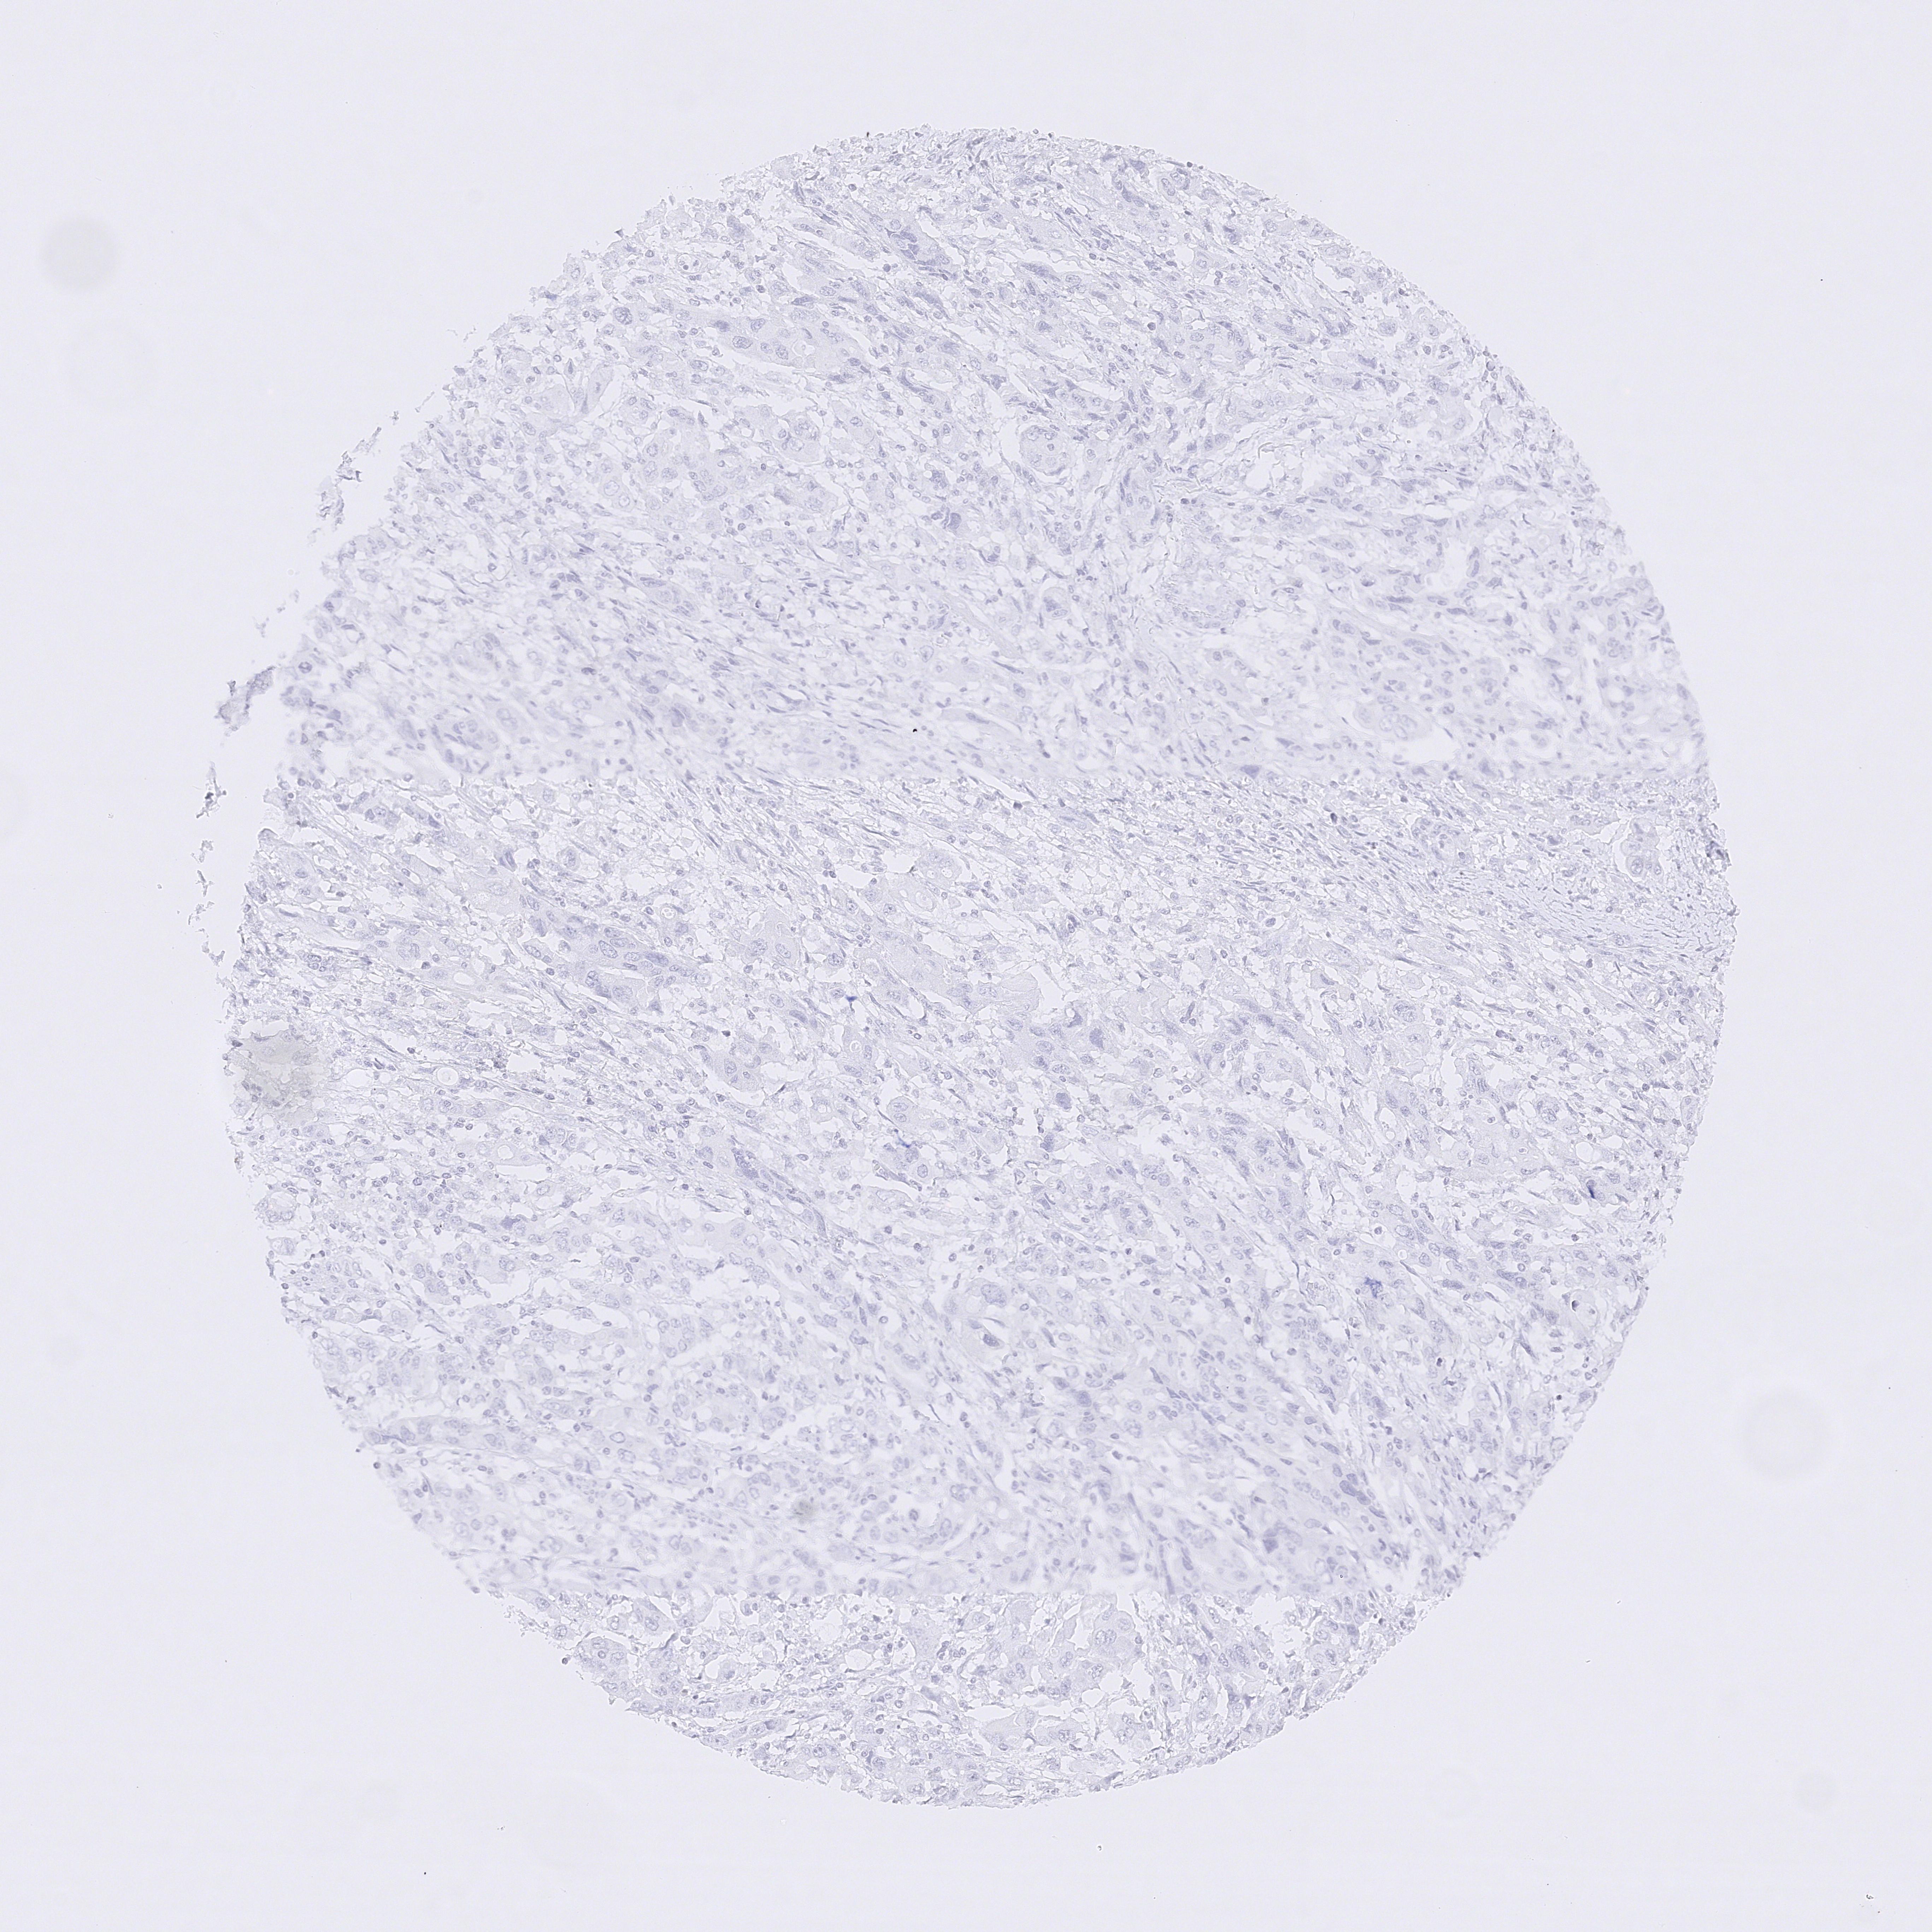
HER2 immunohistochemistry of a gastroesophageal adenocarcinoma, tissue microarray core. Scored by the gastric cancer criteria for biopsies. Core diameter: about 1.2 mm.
IHC score 0, negative.